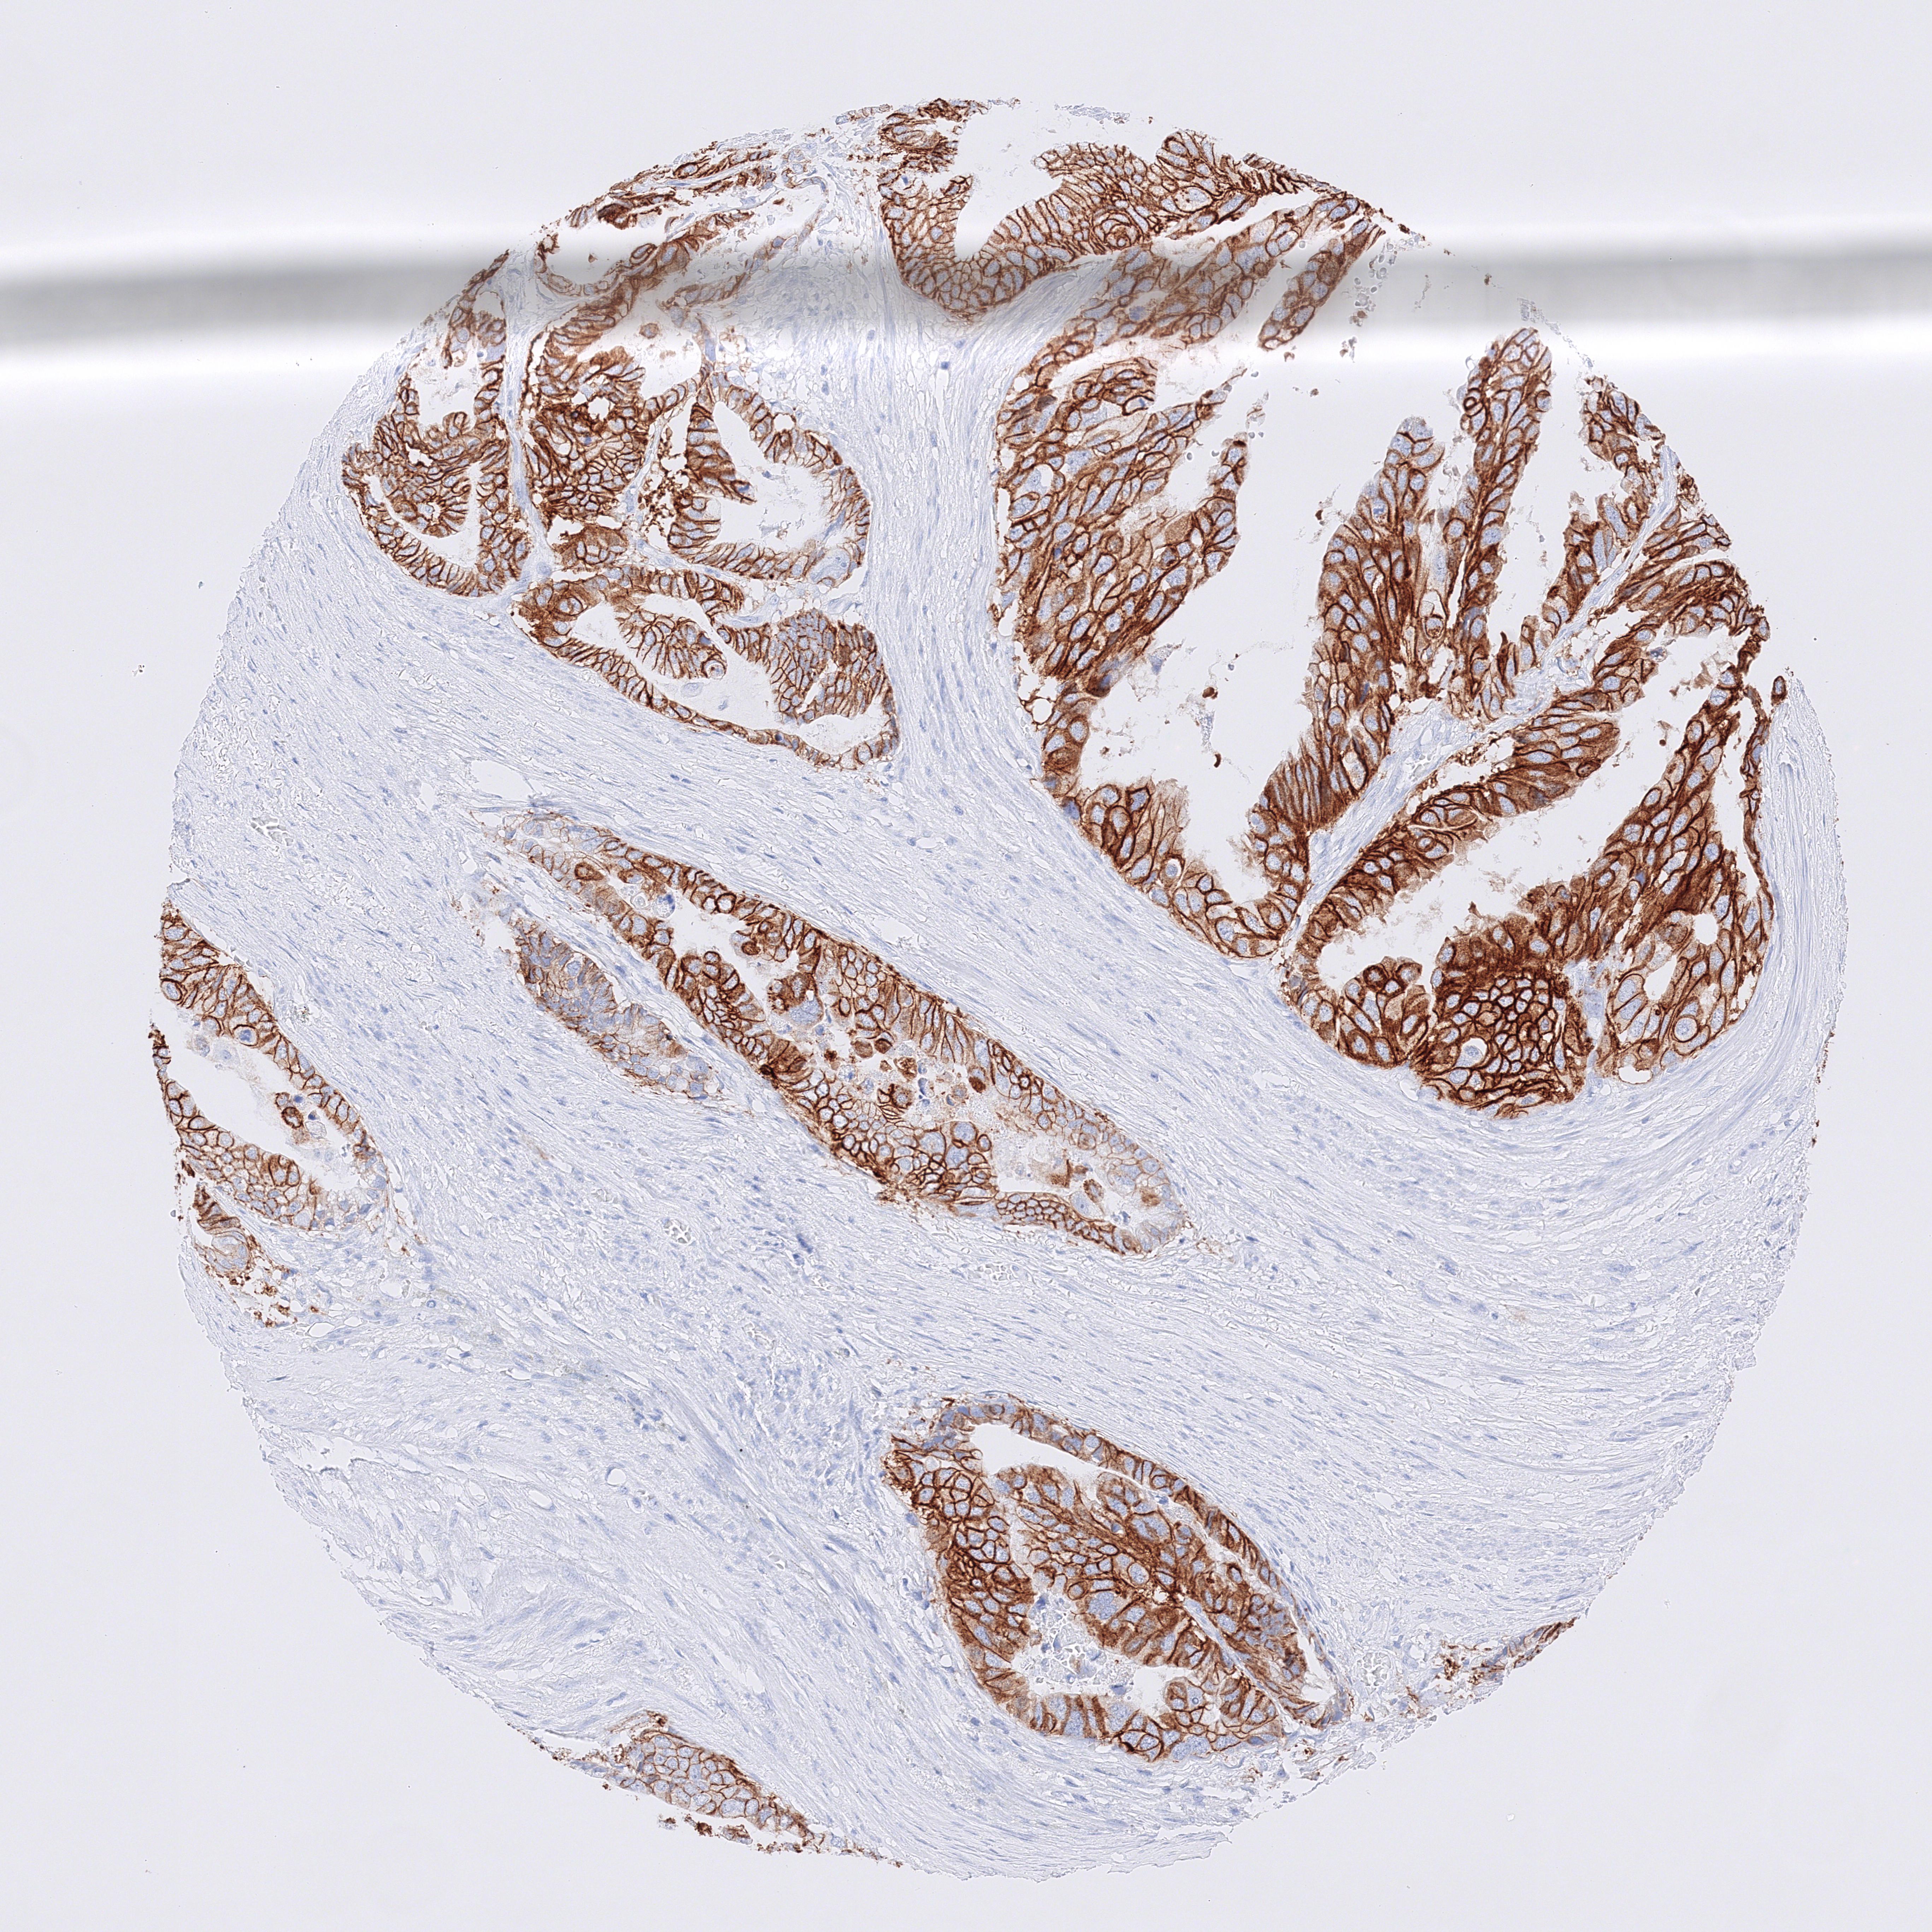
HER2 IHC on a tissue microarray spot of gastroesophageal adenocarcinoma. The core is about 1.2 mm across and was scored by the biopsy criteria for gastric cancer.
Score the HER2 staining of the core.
Score 3+, which is positive.